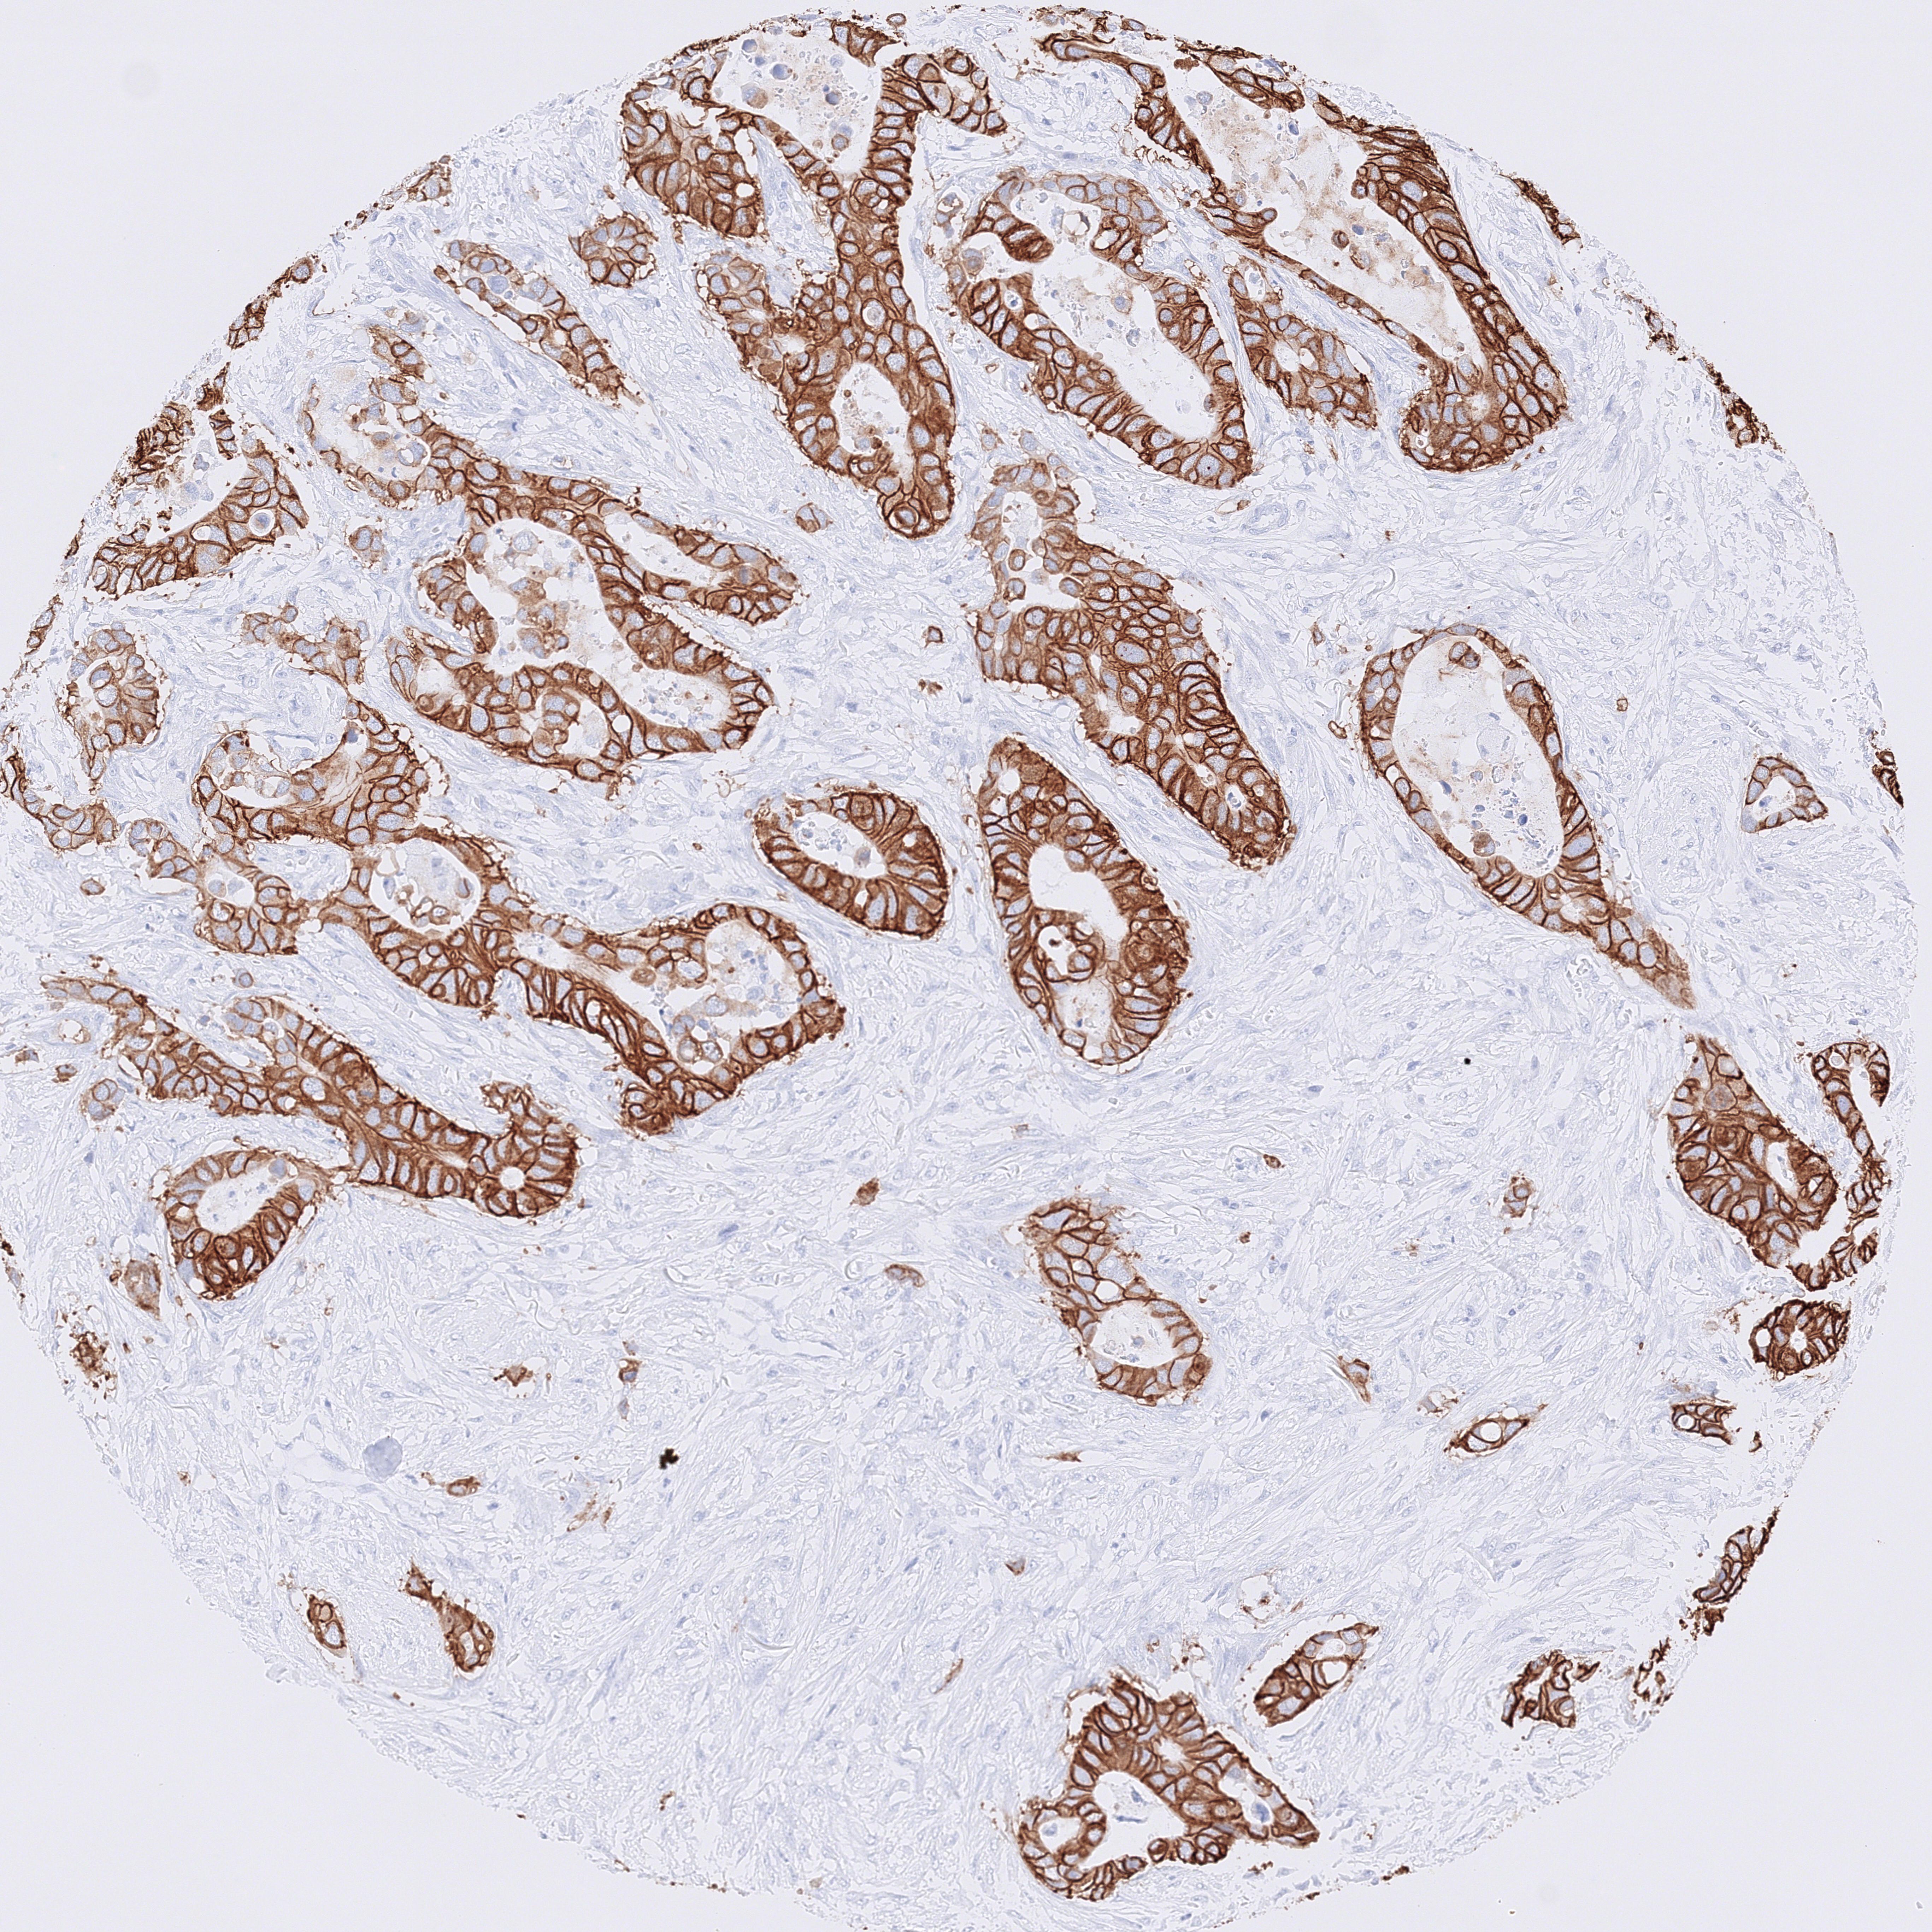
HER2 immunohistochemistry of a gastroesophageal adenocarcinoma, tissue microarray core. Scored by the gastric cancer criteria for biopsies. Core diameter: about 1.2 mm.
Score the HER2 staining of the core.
IHC score 3+, positive.